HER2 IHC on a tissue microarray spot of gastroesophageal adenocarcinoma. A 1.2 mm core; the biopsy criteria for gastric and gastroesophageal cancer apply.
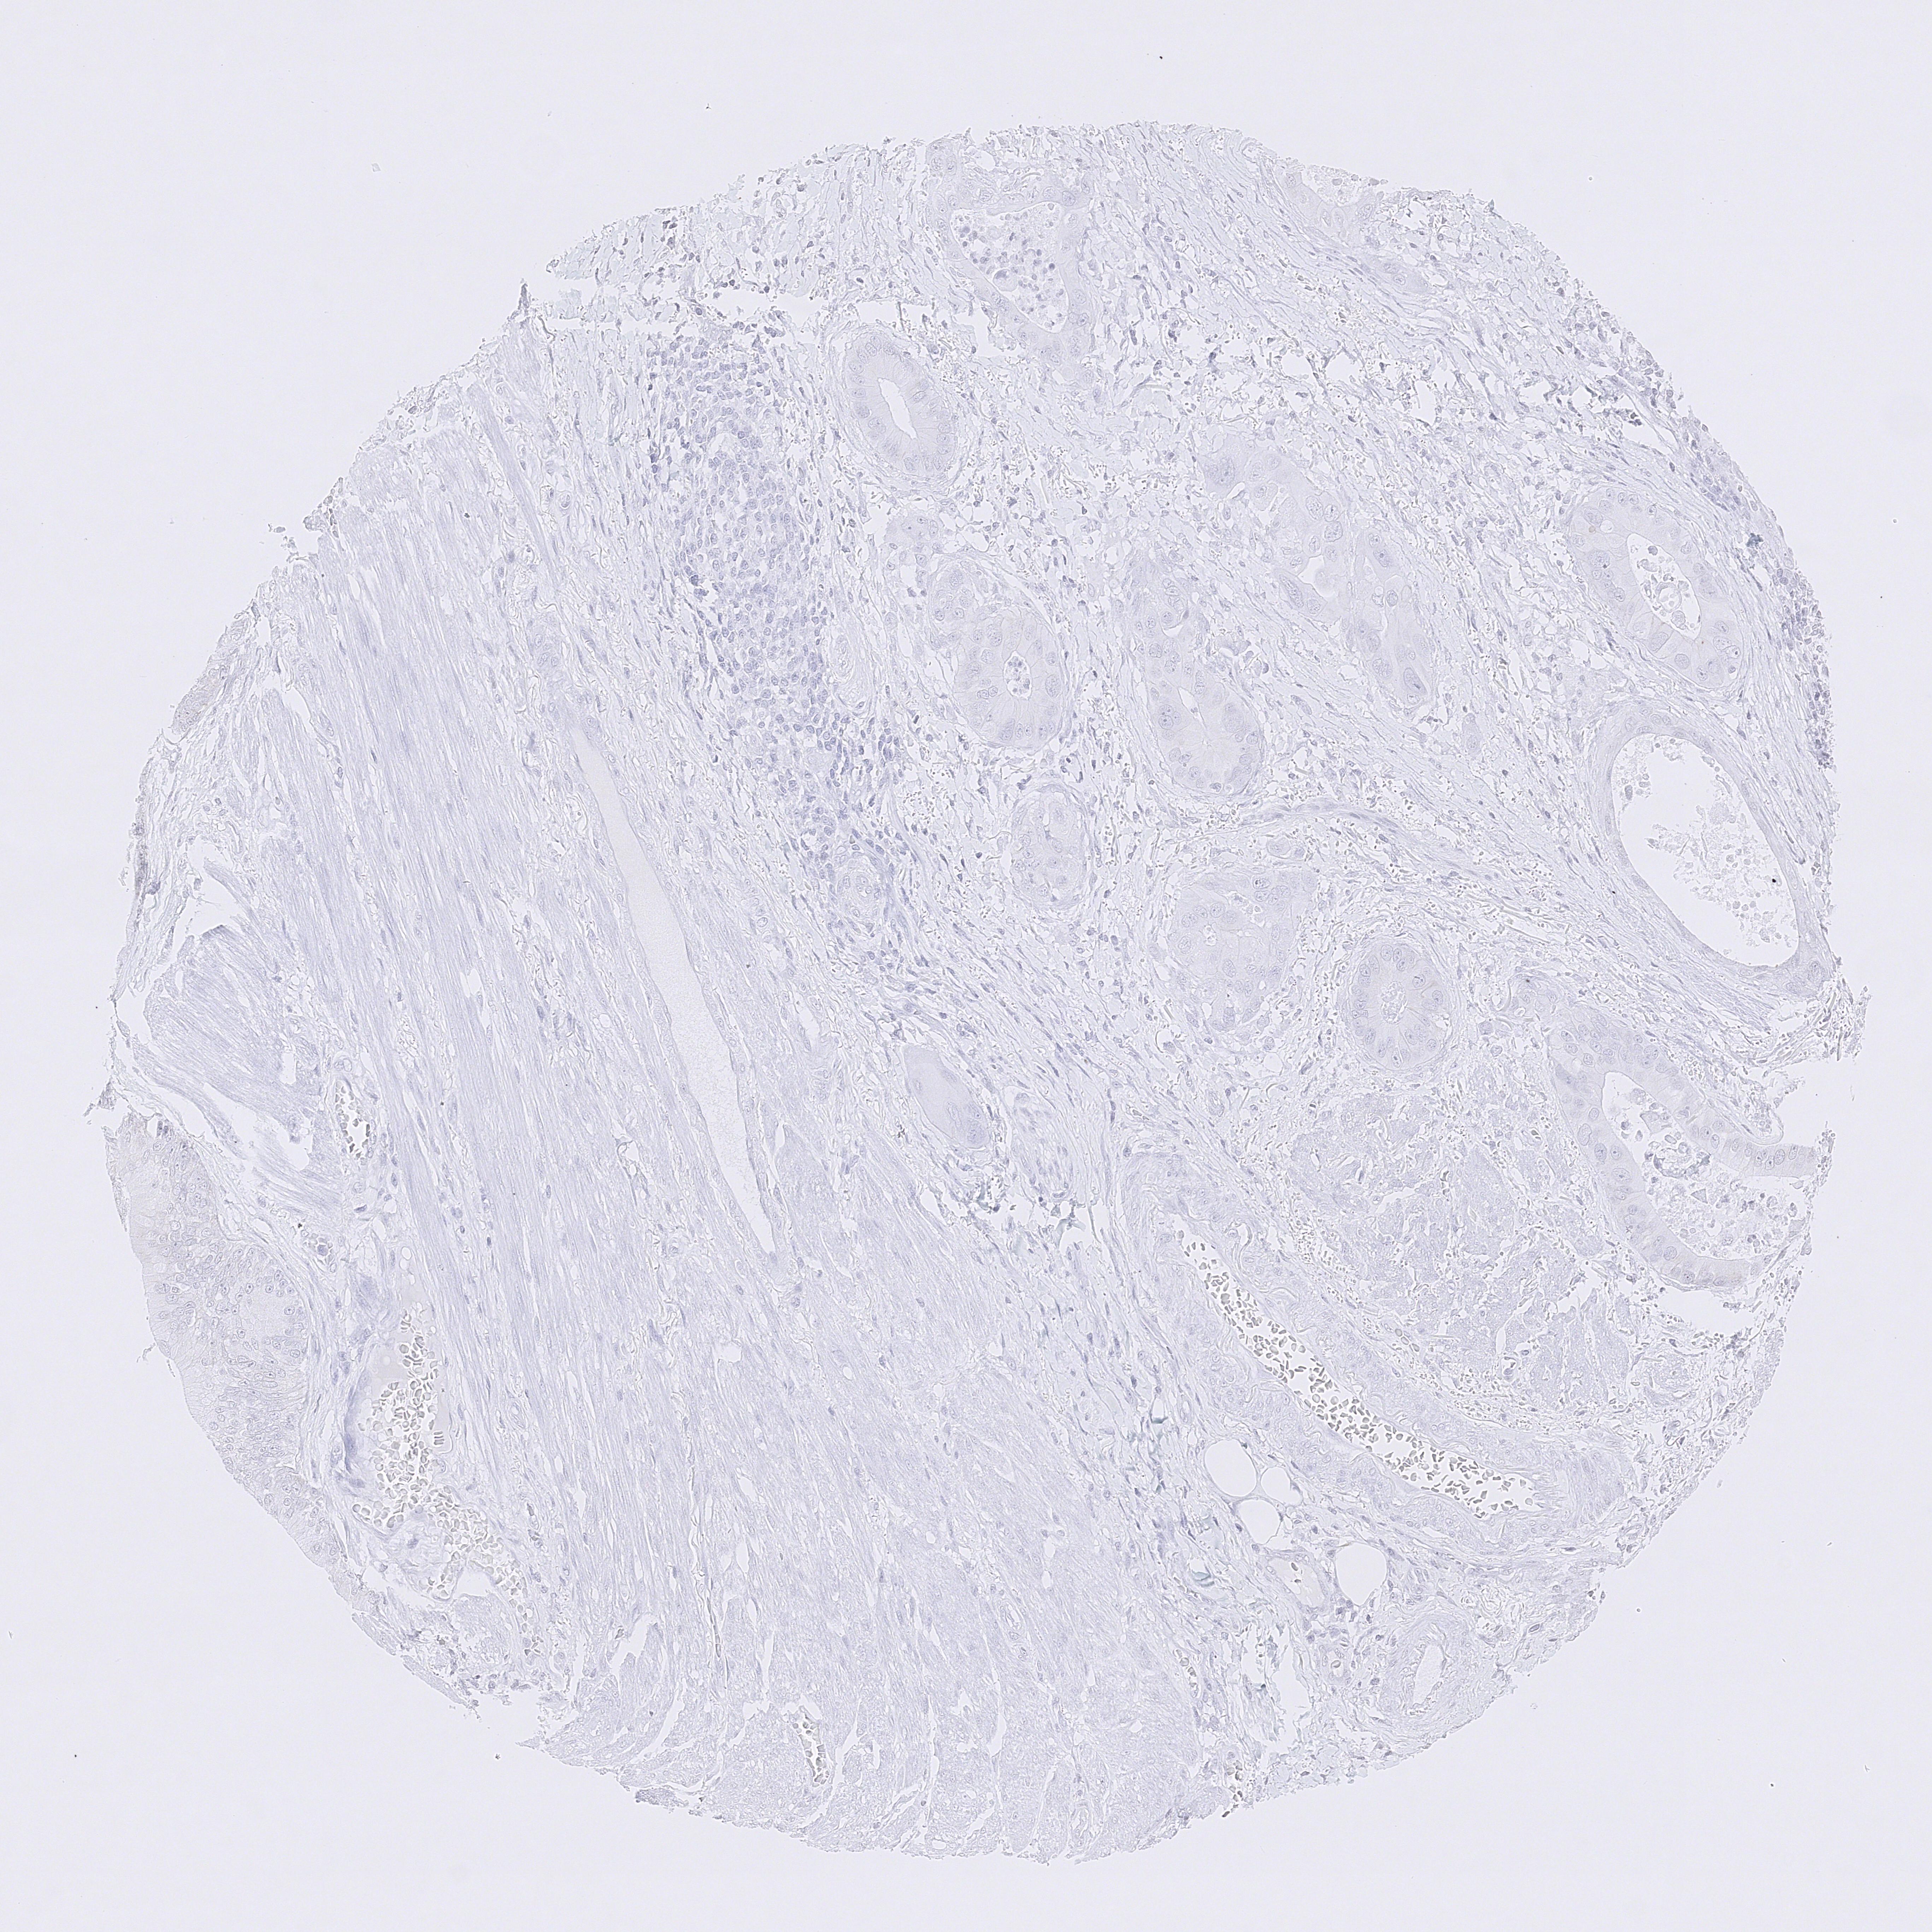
HER2 IHC score: 0
Interpretation: negative